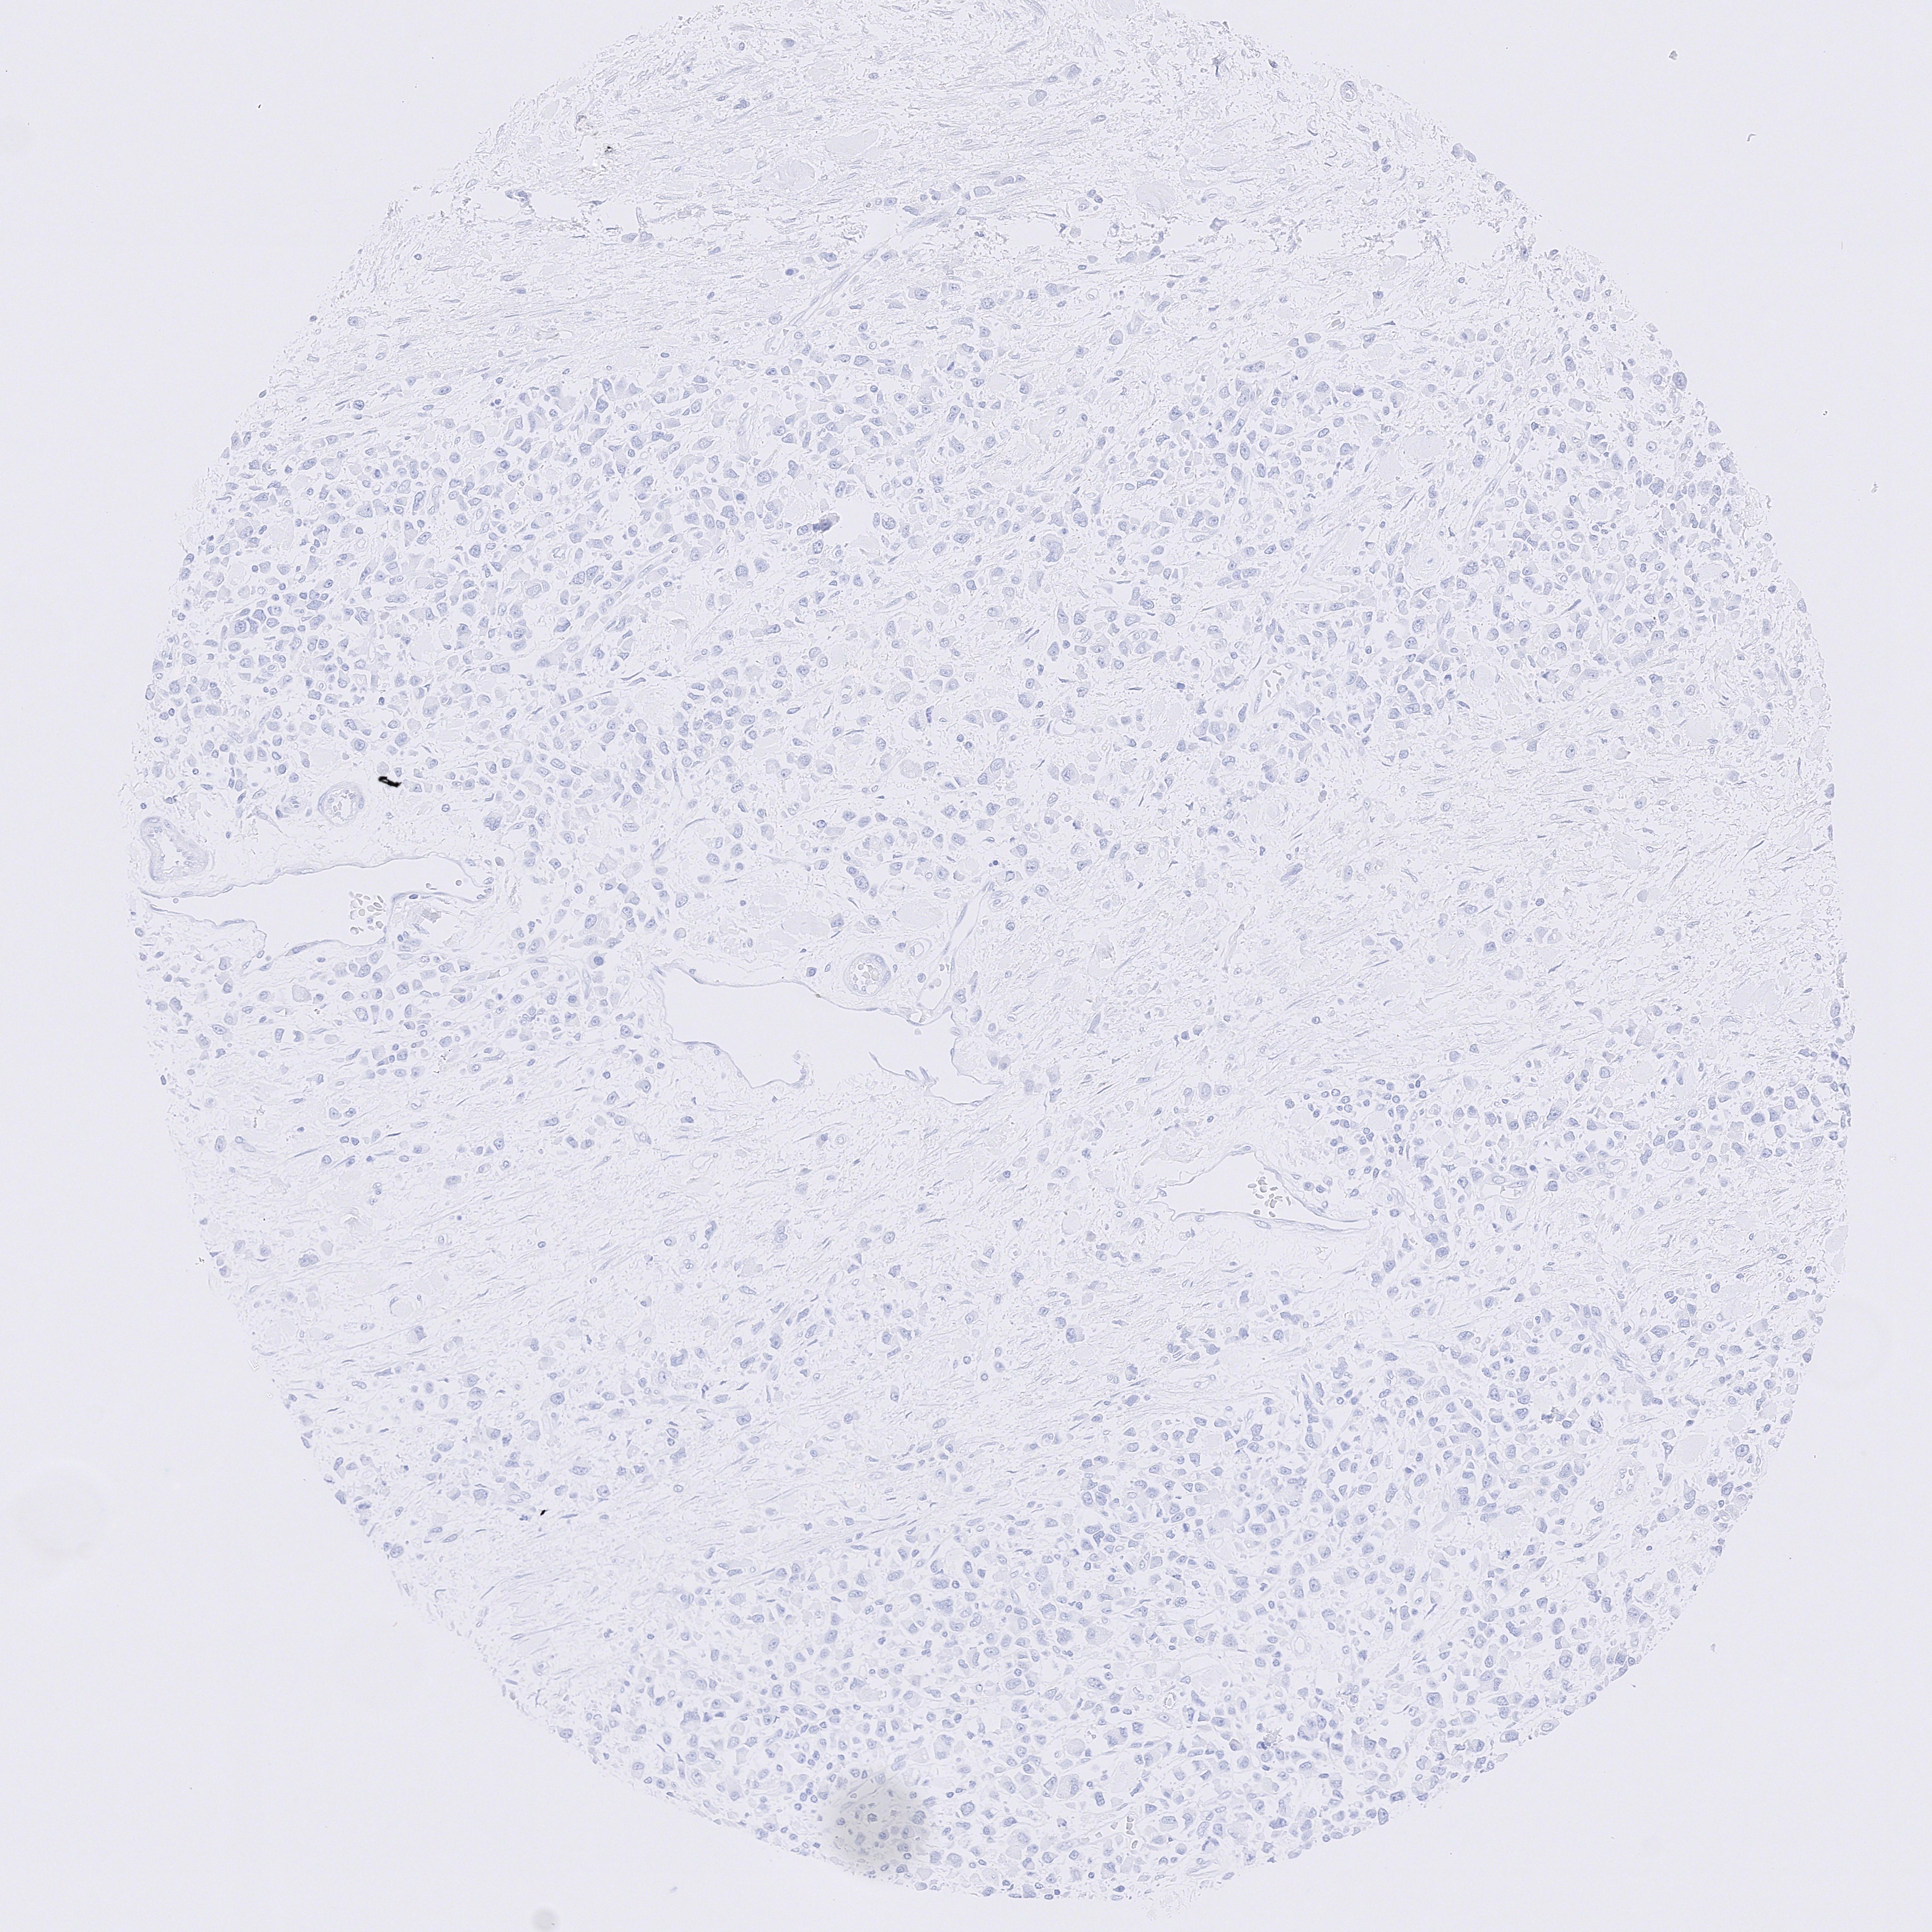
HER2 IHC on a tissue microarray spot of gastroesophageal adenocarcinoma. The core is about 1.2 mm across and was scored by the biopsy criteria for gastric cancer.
HER2 IHC score: 0, negative. This score means no group of 5 or more tumor cells with membrane staining.